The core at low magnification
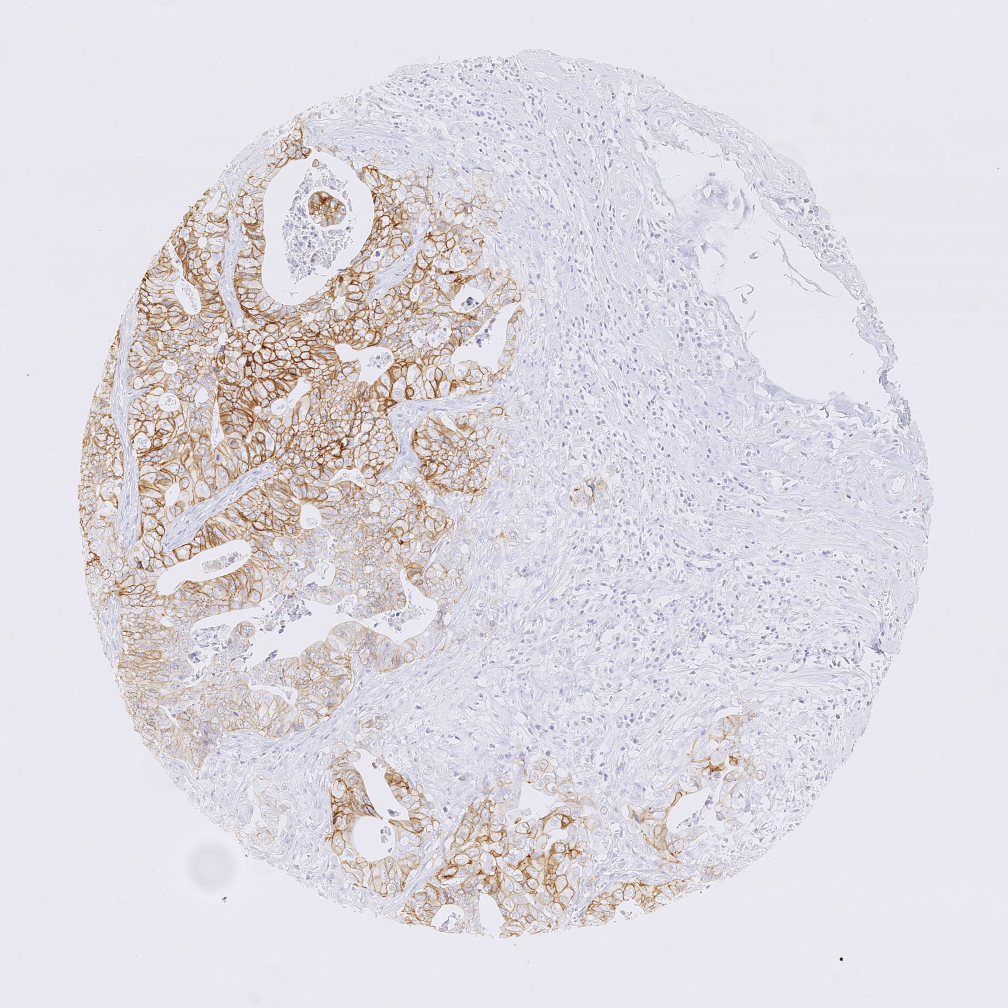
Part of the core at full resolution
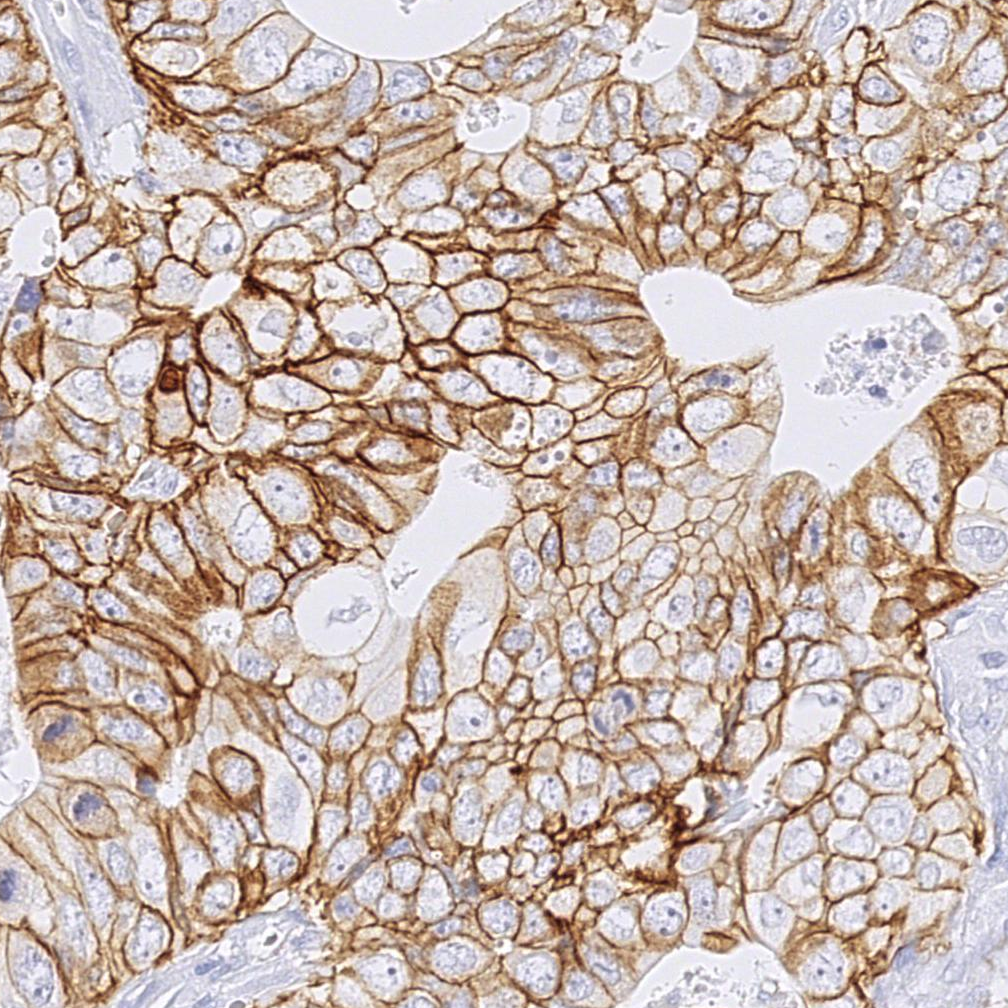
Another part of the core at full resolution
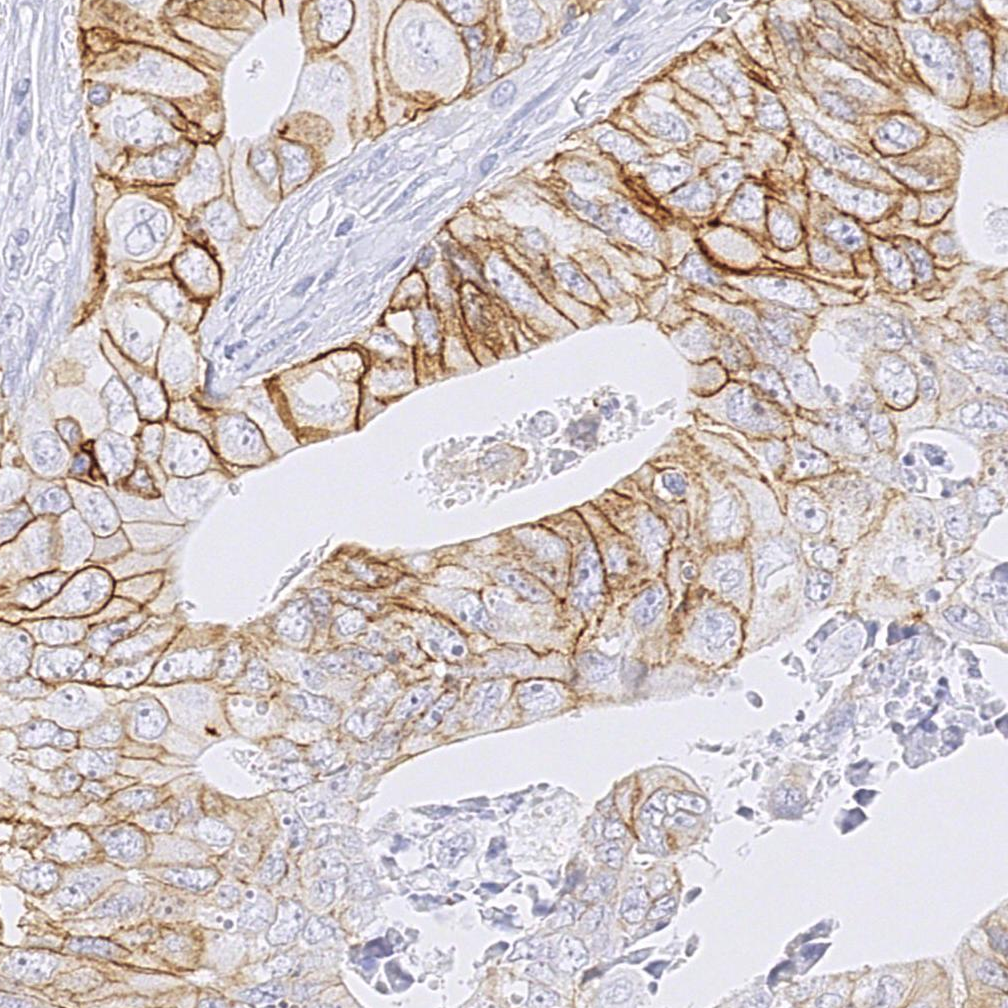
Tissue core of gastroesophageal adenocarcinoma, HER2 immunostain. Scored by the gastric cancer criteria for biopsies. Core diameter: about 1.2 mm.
IHC score: 3+, positive. This score means strong complete, basolateral or lateral membrane staining in a group of at least 5 tumor cells.